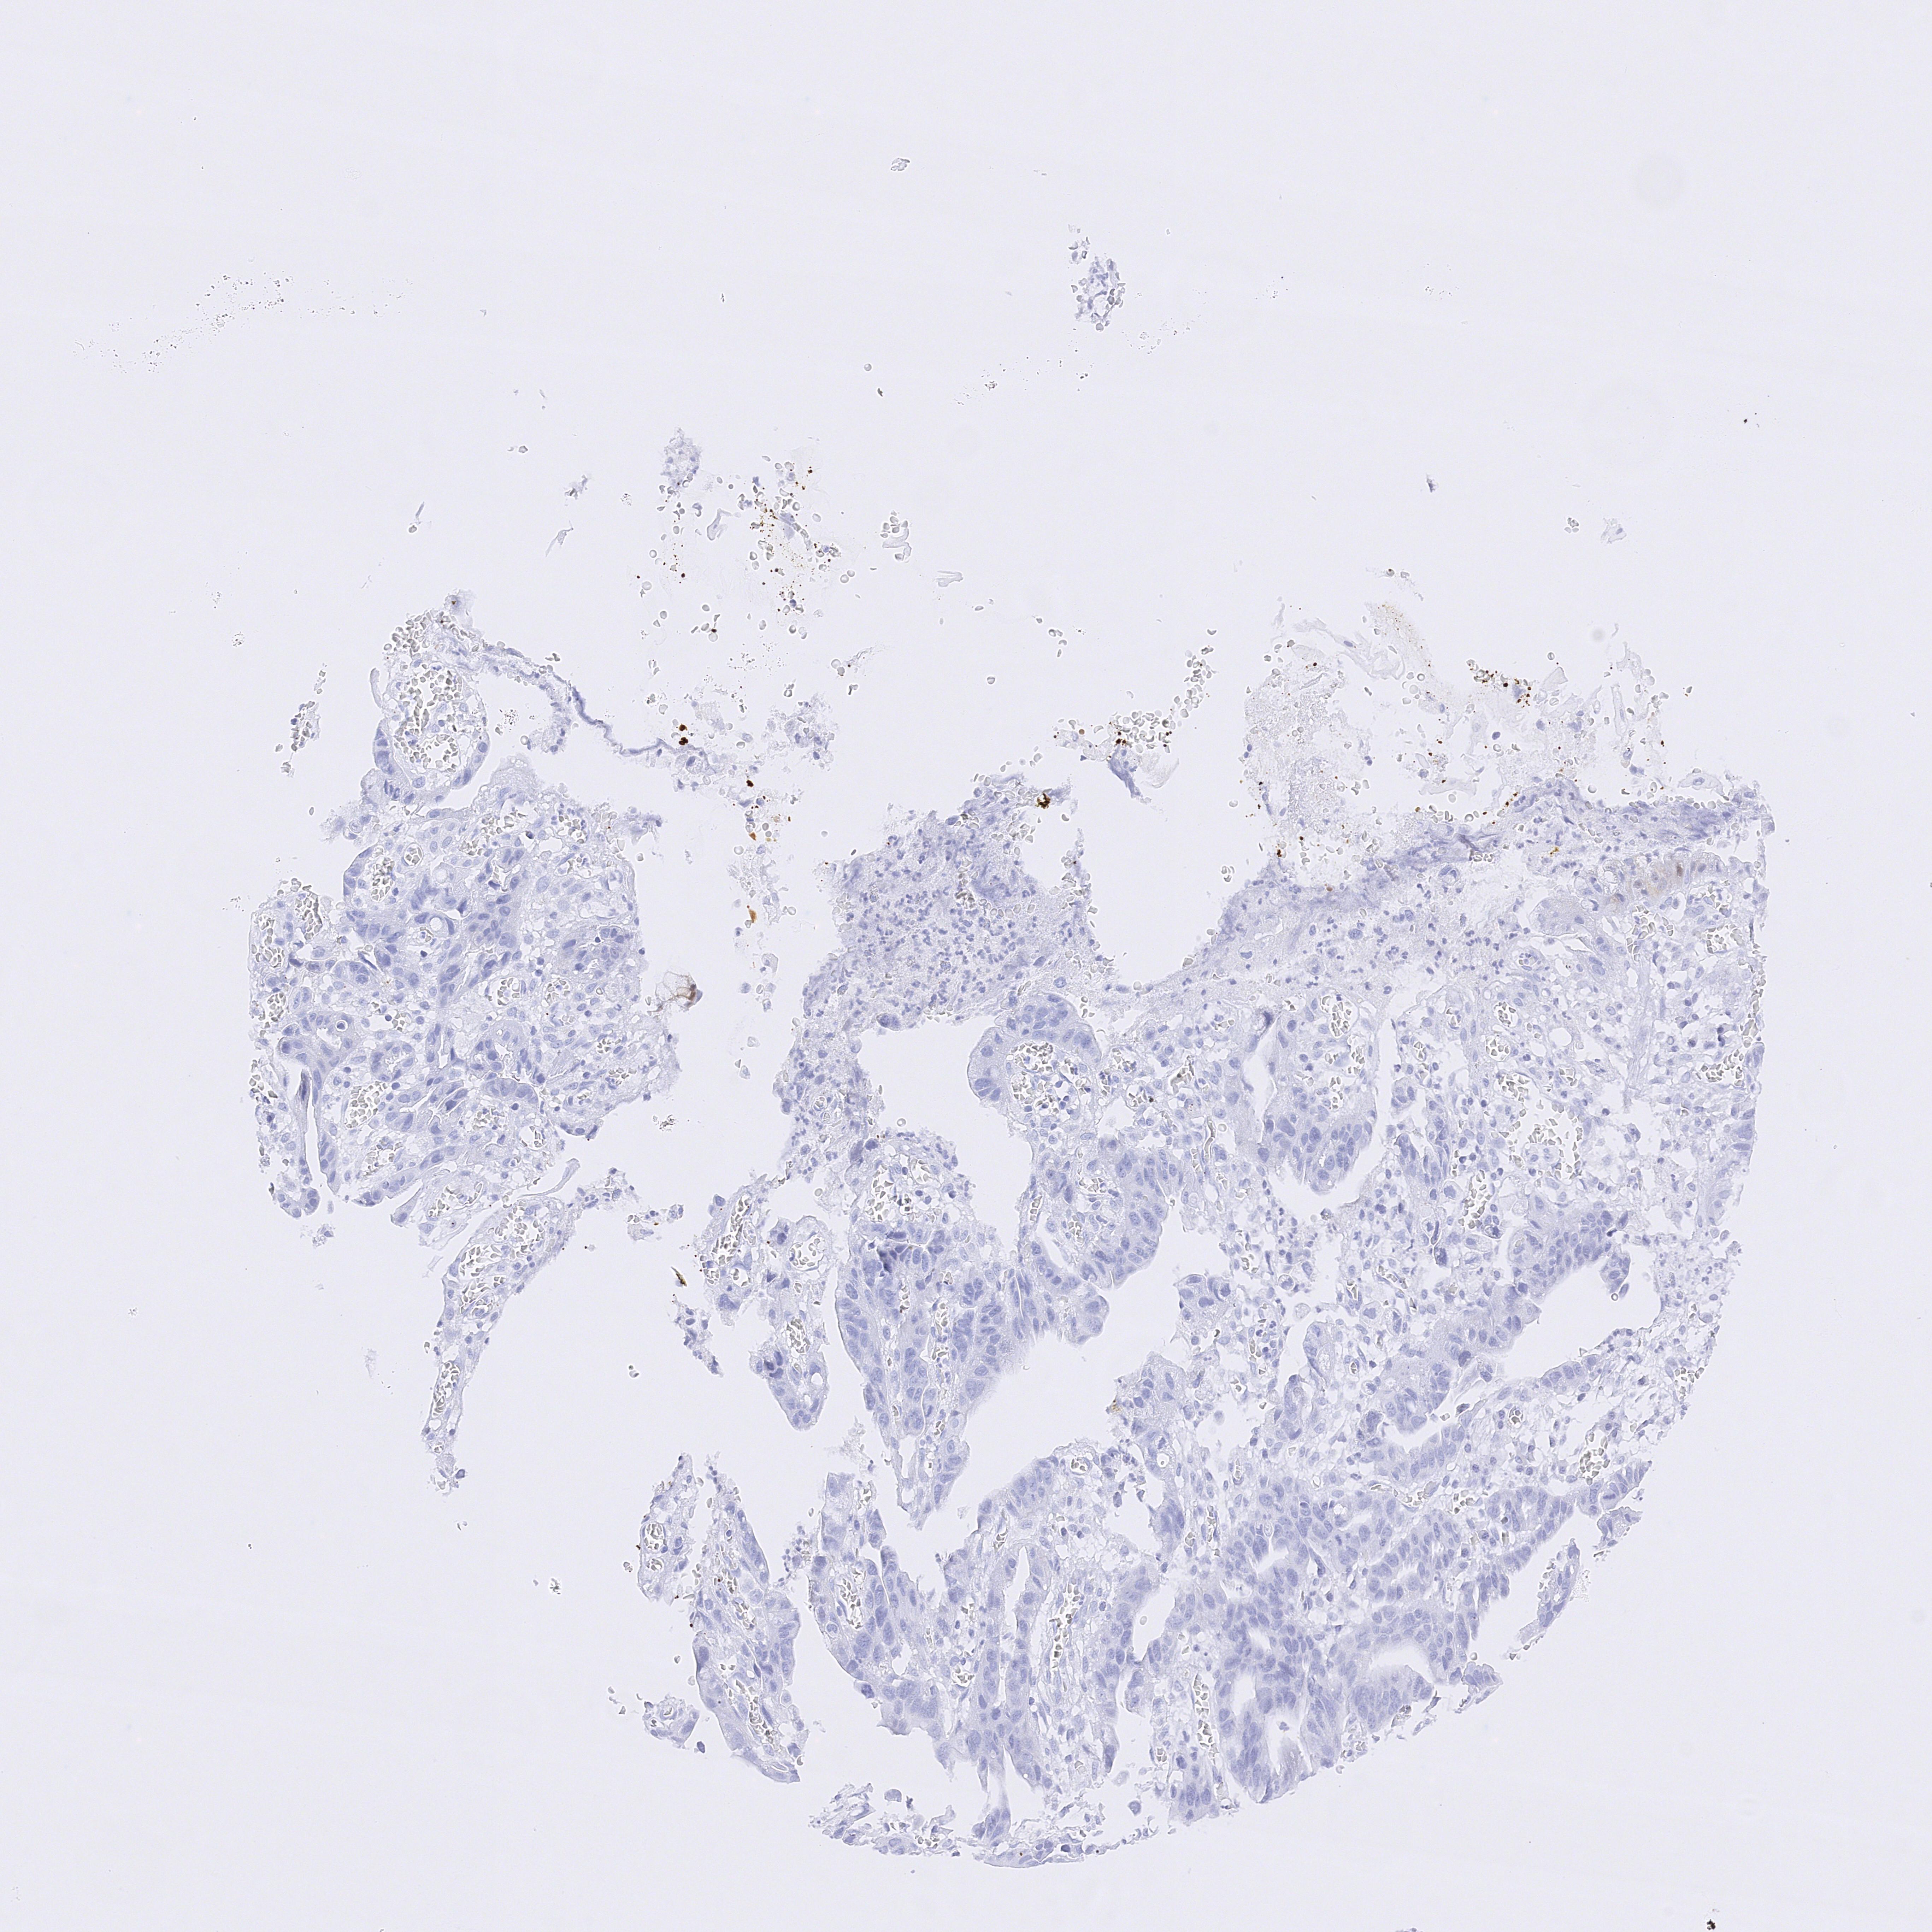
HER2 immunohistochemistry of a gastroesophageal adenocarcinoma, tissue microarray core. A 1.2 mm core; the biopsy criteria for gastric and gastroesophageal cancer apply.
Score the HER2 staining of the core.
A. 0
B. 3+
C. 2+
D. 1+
A. 0